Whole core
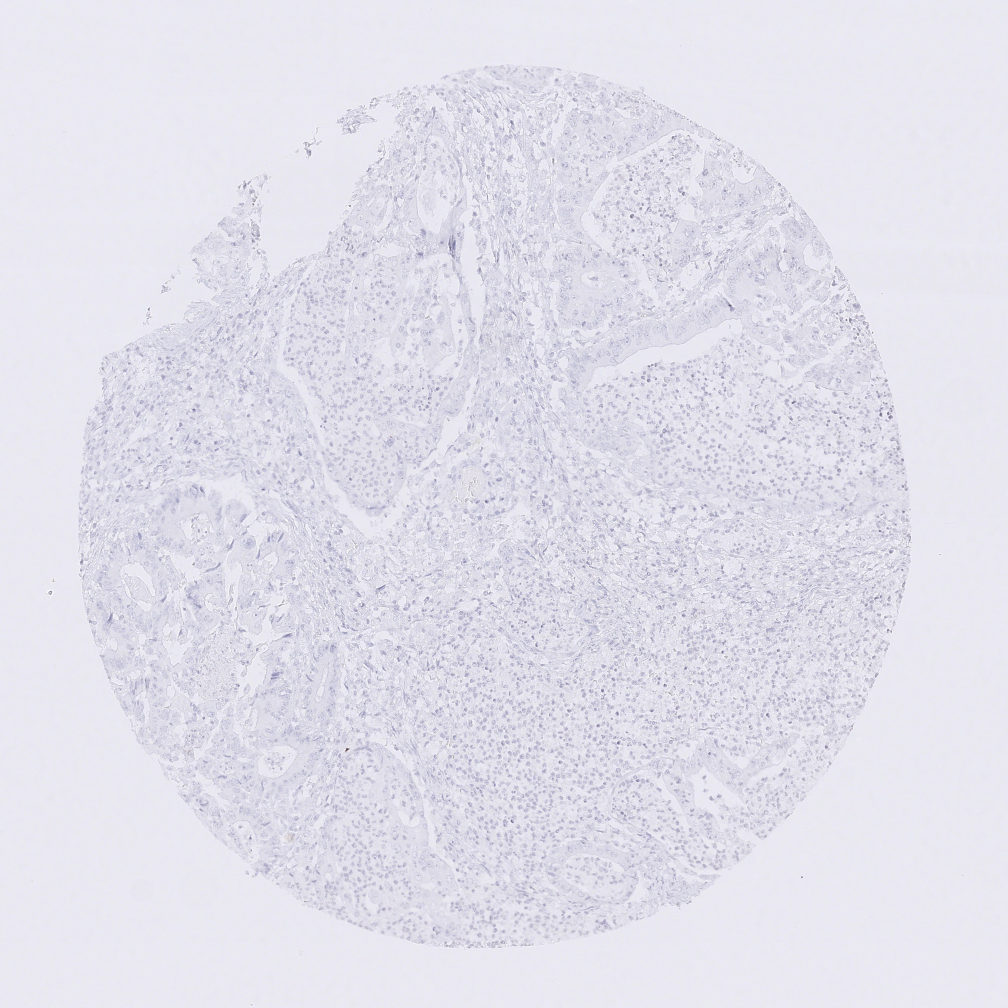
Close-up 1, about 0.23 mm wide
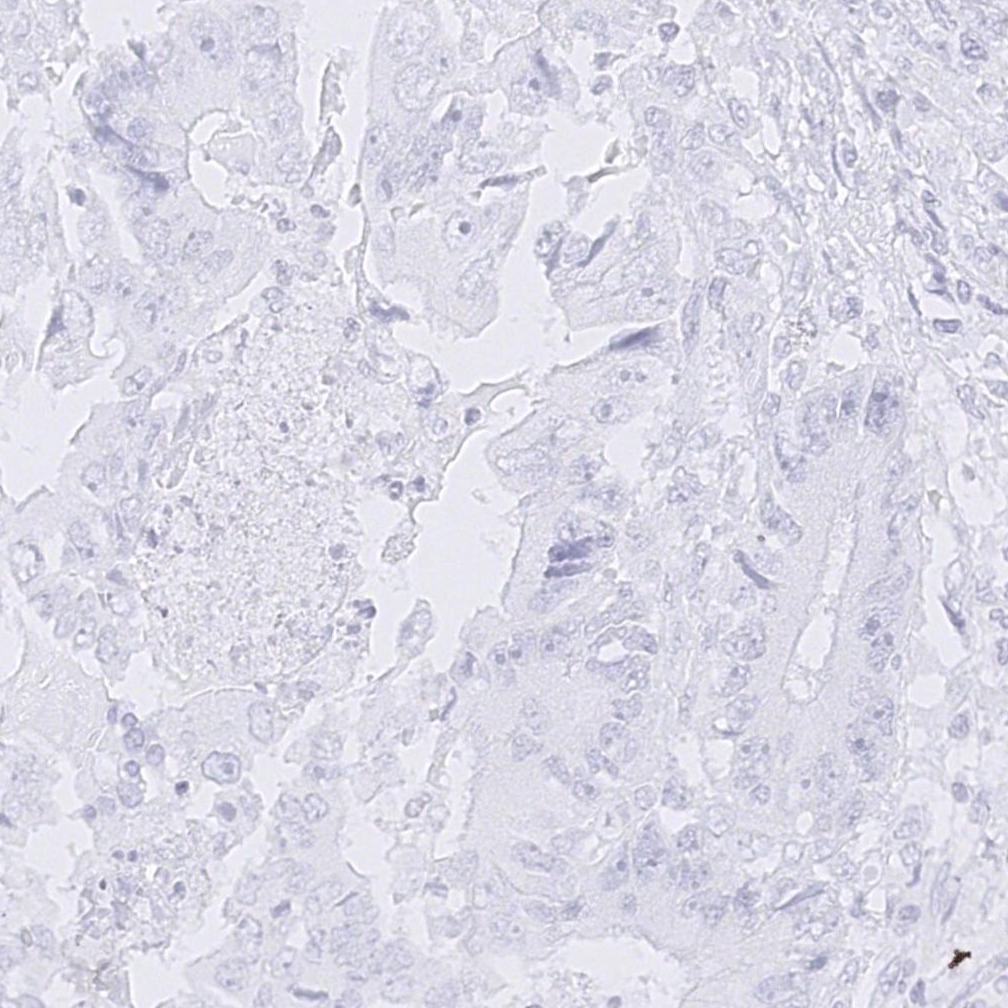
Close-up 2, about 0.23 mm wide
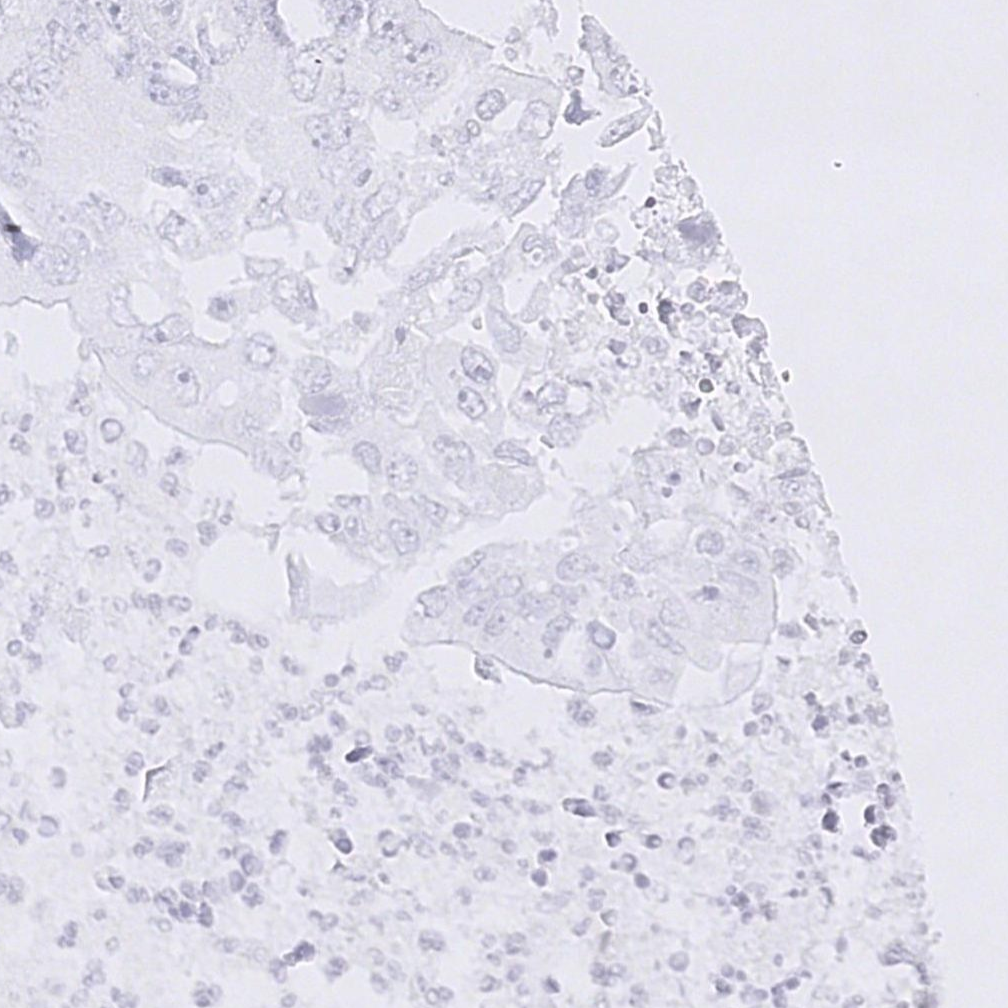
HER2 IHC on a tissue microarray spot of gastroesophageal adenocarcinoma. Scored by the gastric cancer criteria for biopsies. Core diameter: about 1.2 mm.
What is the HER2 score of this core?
Score 0, which is negative.